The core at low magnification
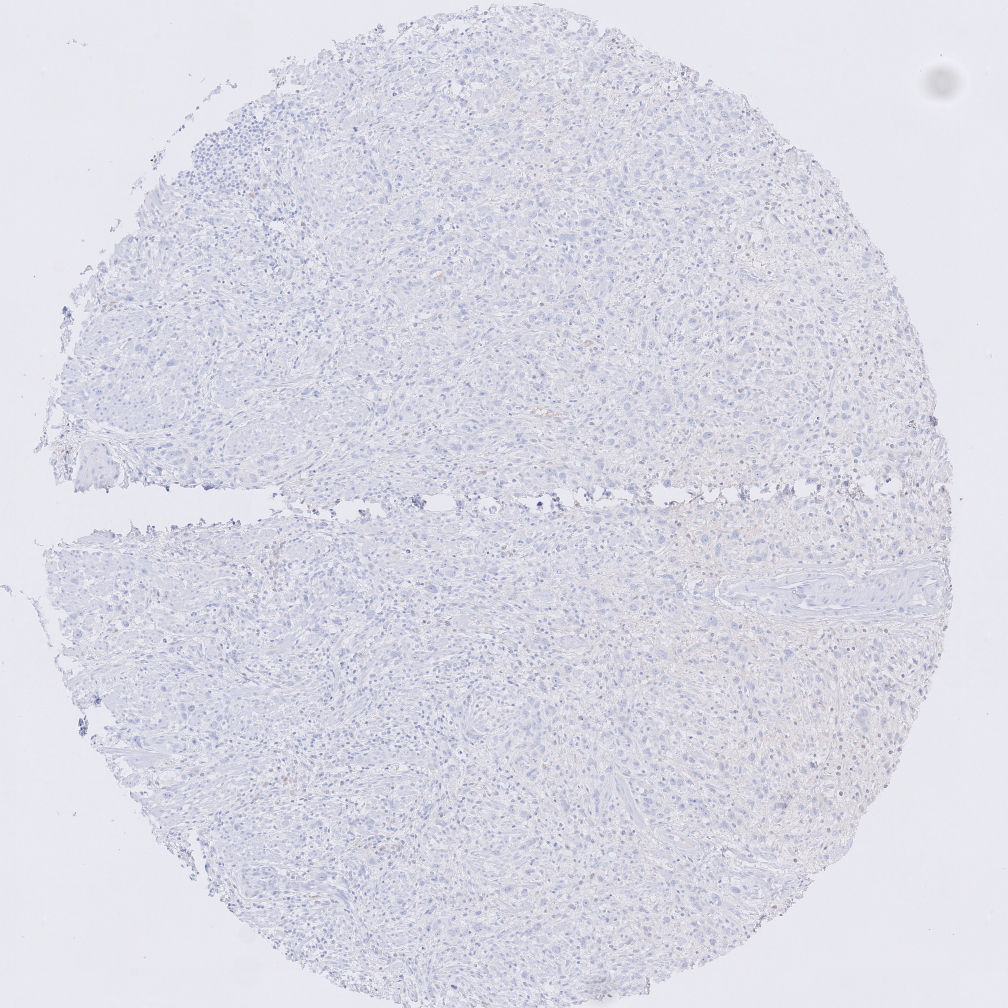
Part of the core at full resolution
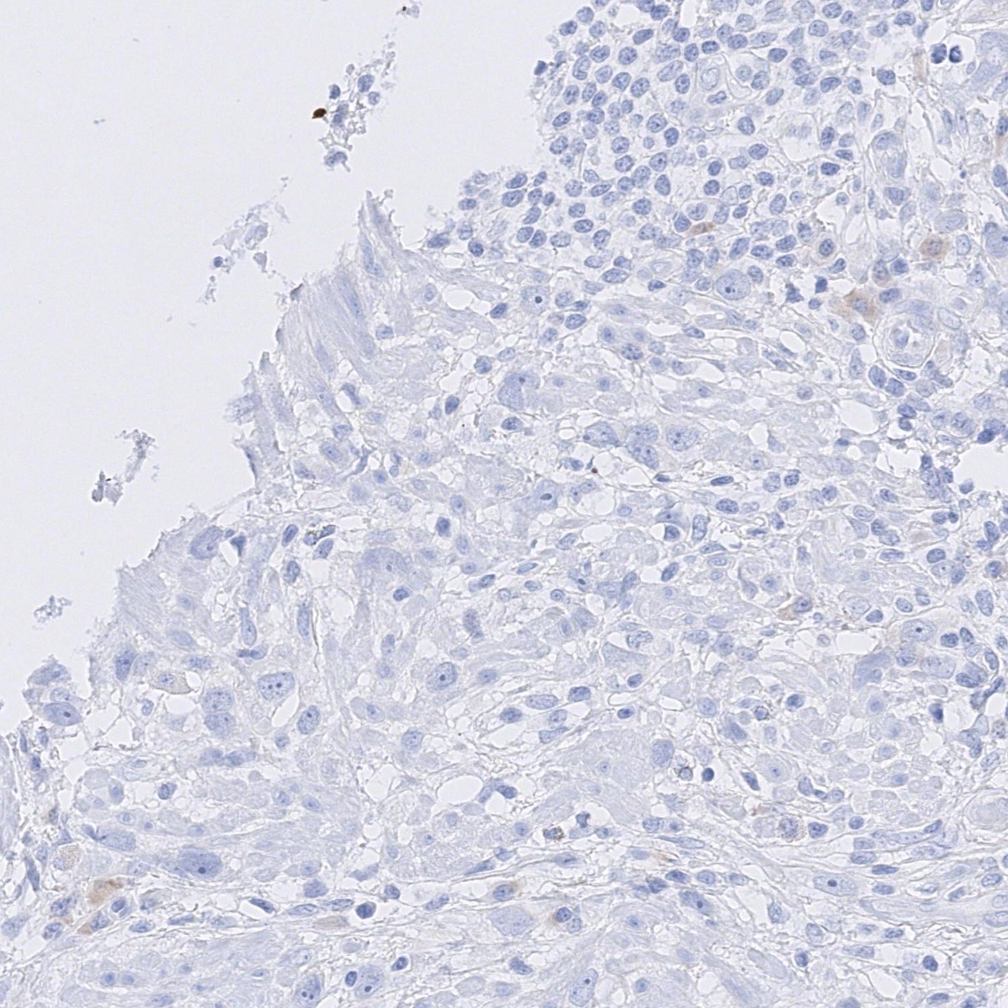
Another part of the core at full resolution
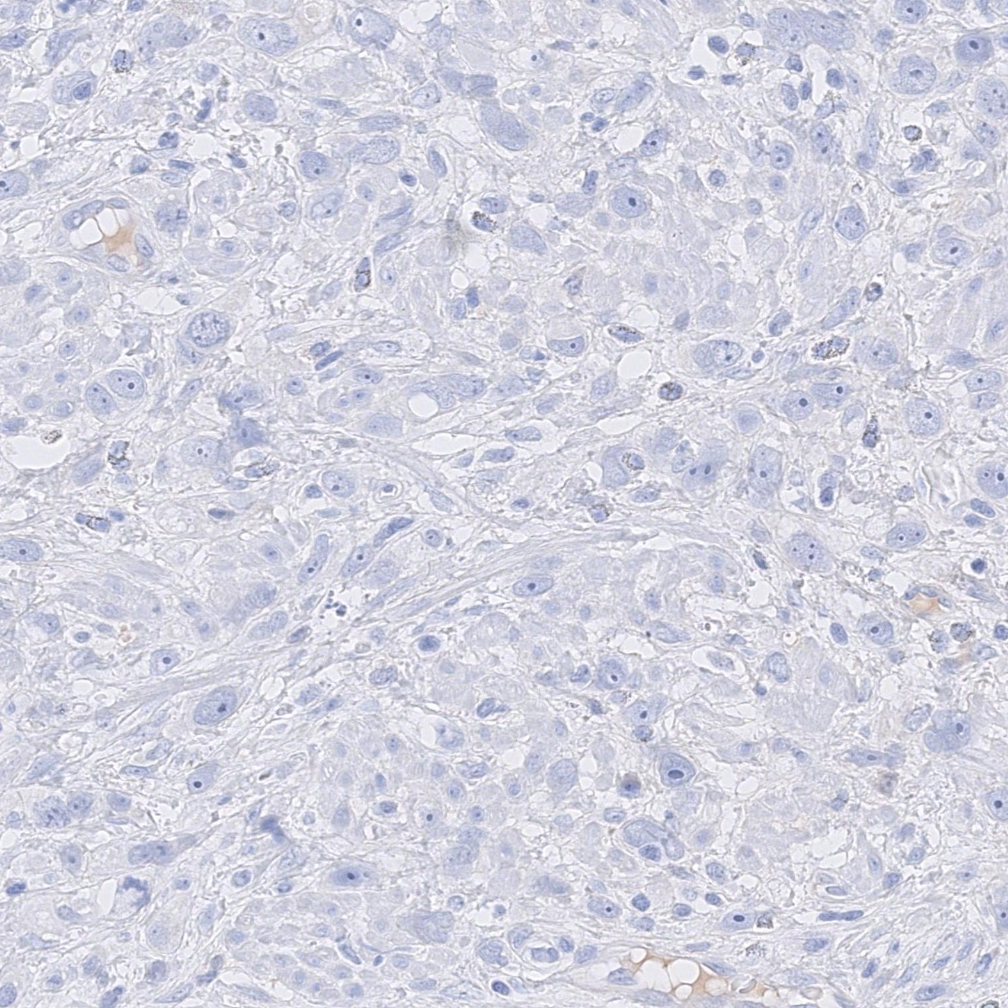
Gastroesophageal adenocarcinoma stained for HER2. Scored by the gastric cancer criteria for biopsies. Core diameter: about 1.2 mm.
HER2 status: negative